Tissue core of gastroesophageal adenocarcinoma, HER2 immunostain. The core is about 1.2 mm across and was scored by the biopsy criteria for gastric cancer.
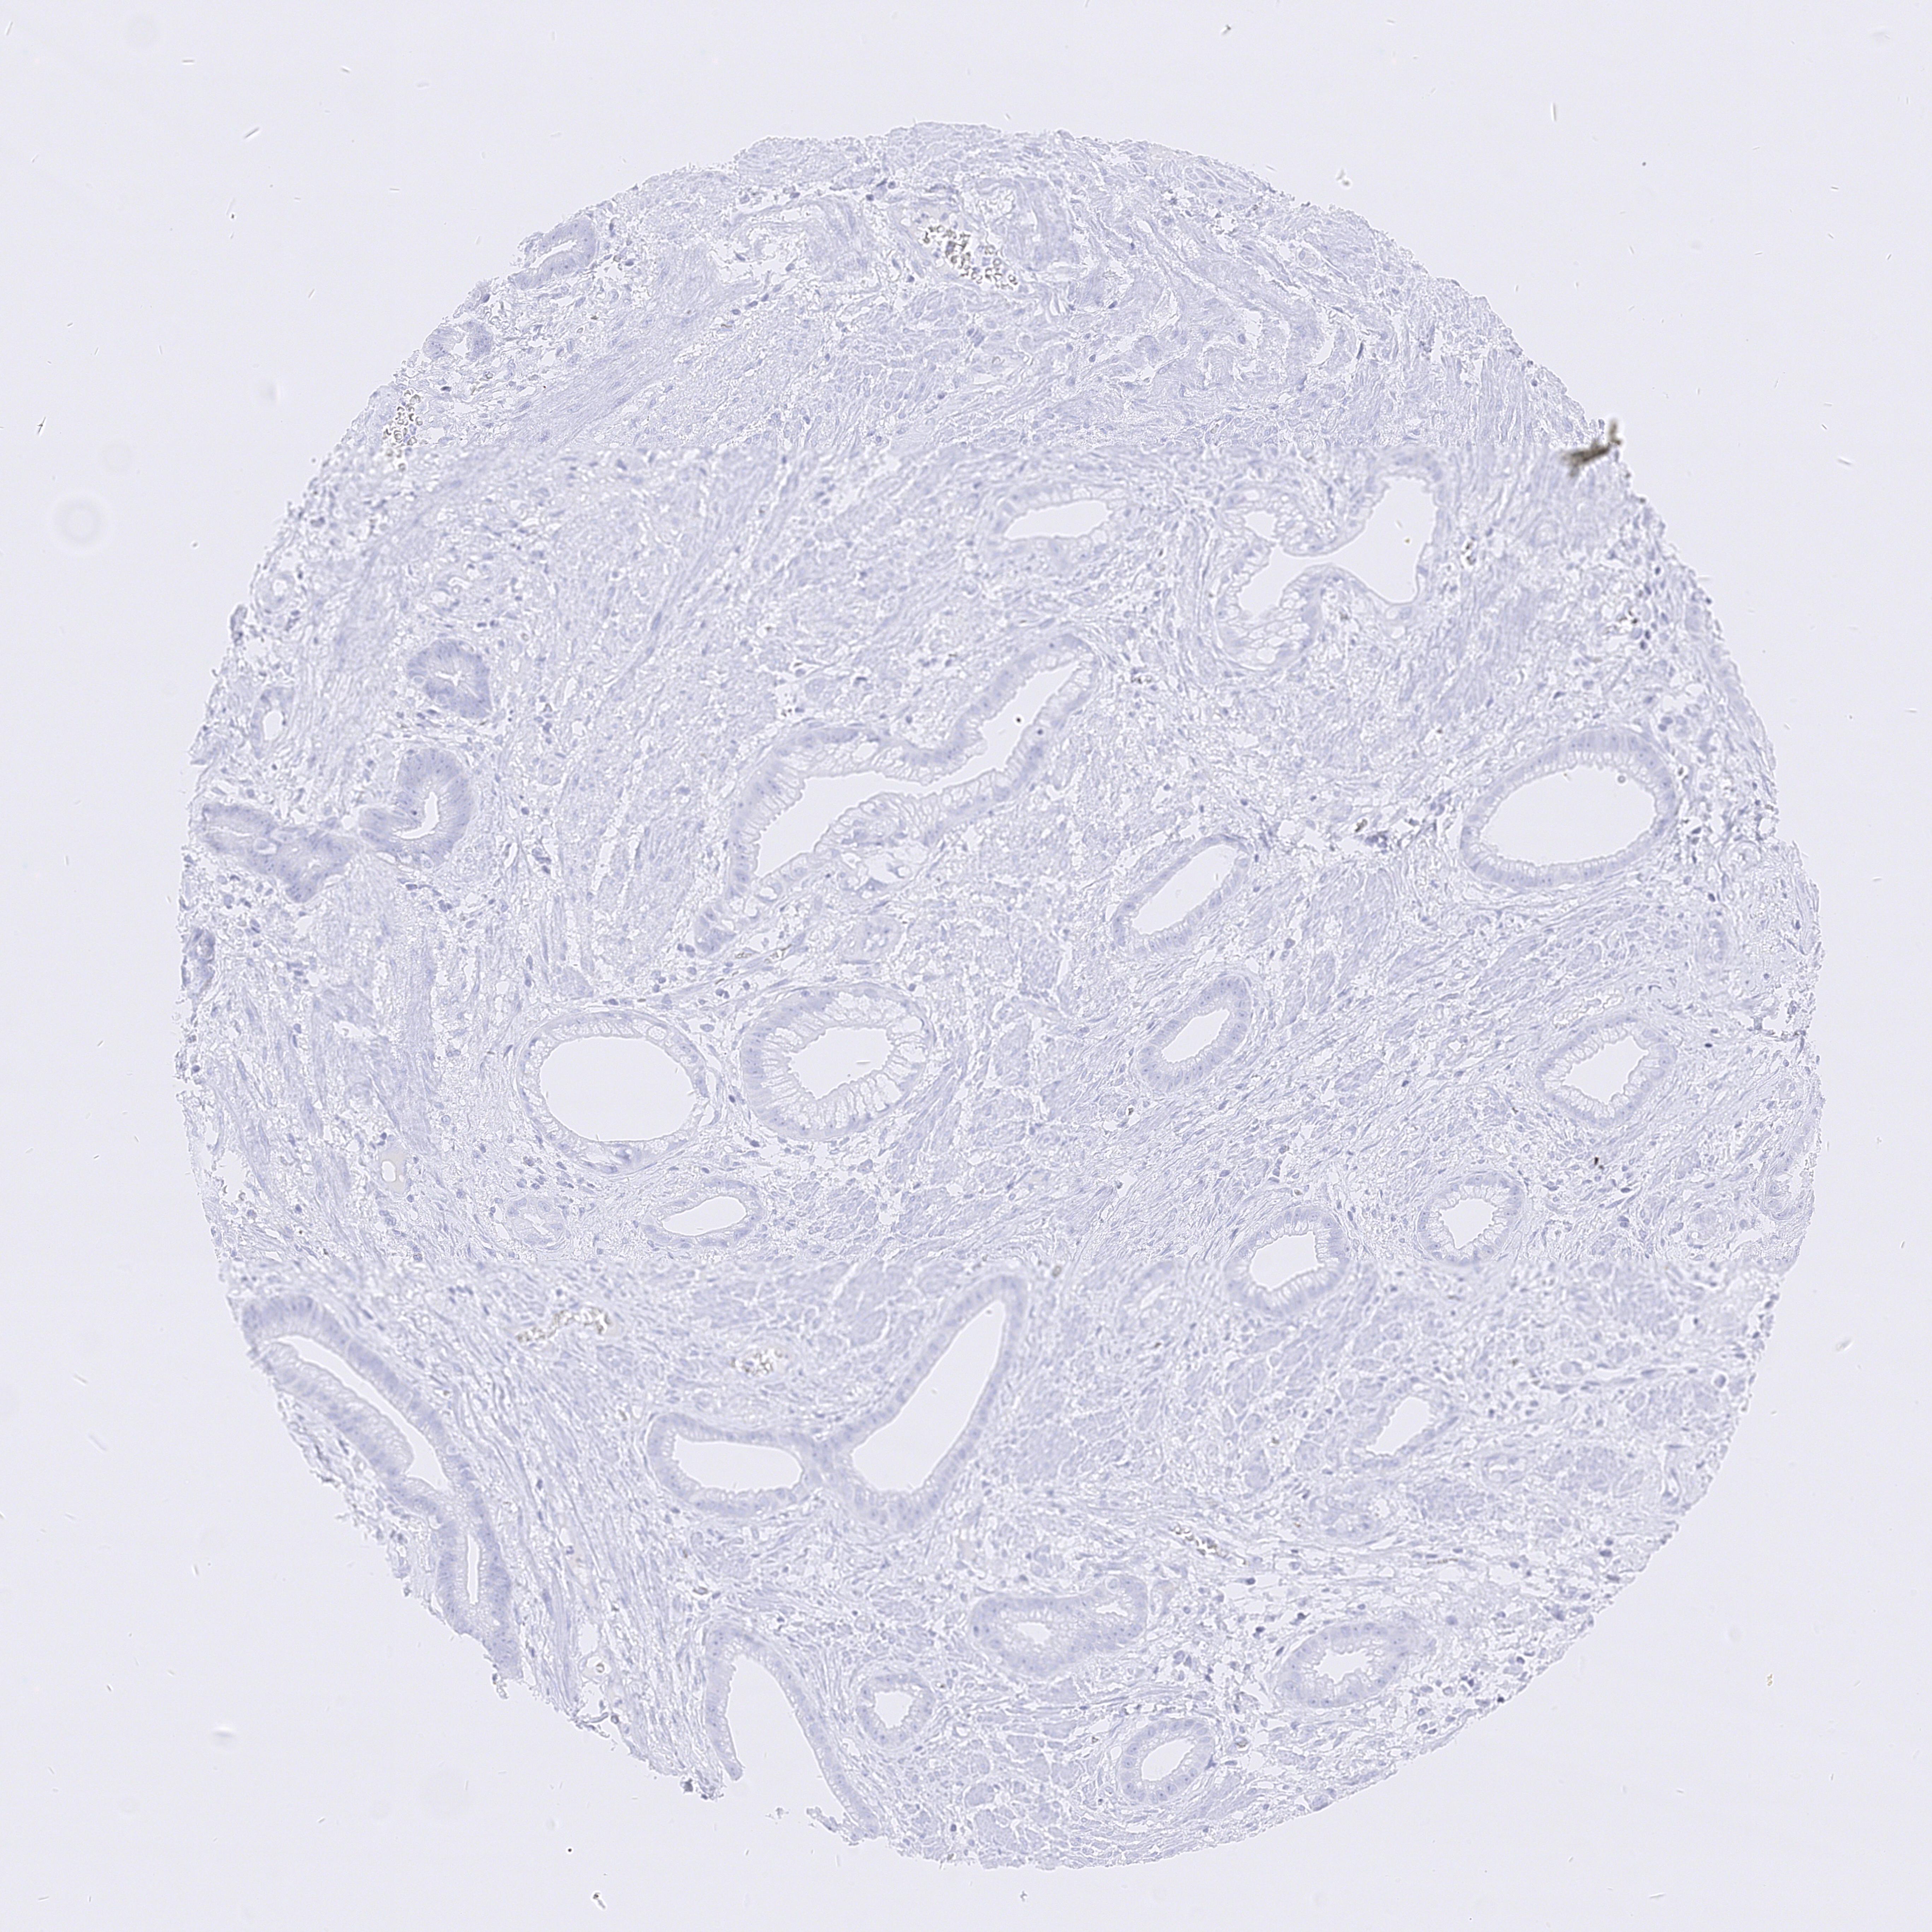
HER2 score: 0 (negative).